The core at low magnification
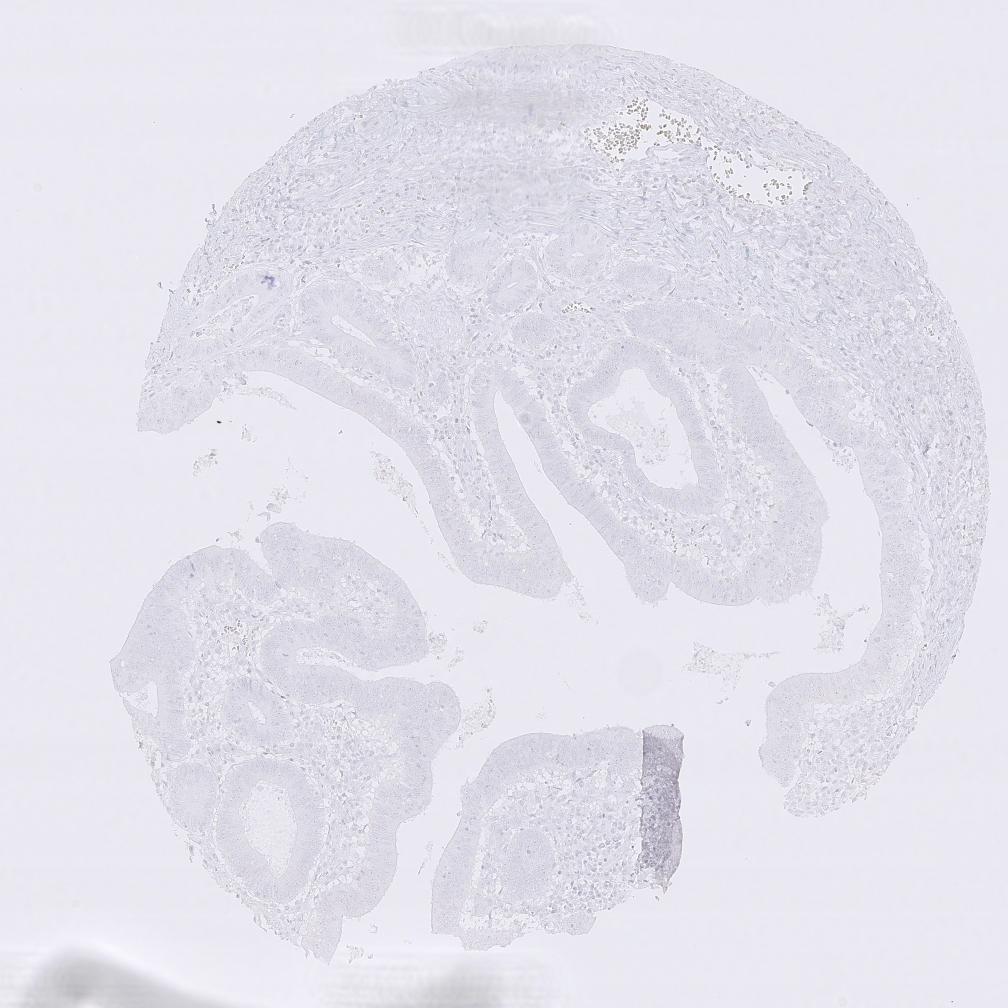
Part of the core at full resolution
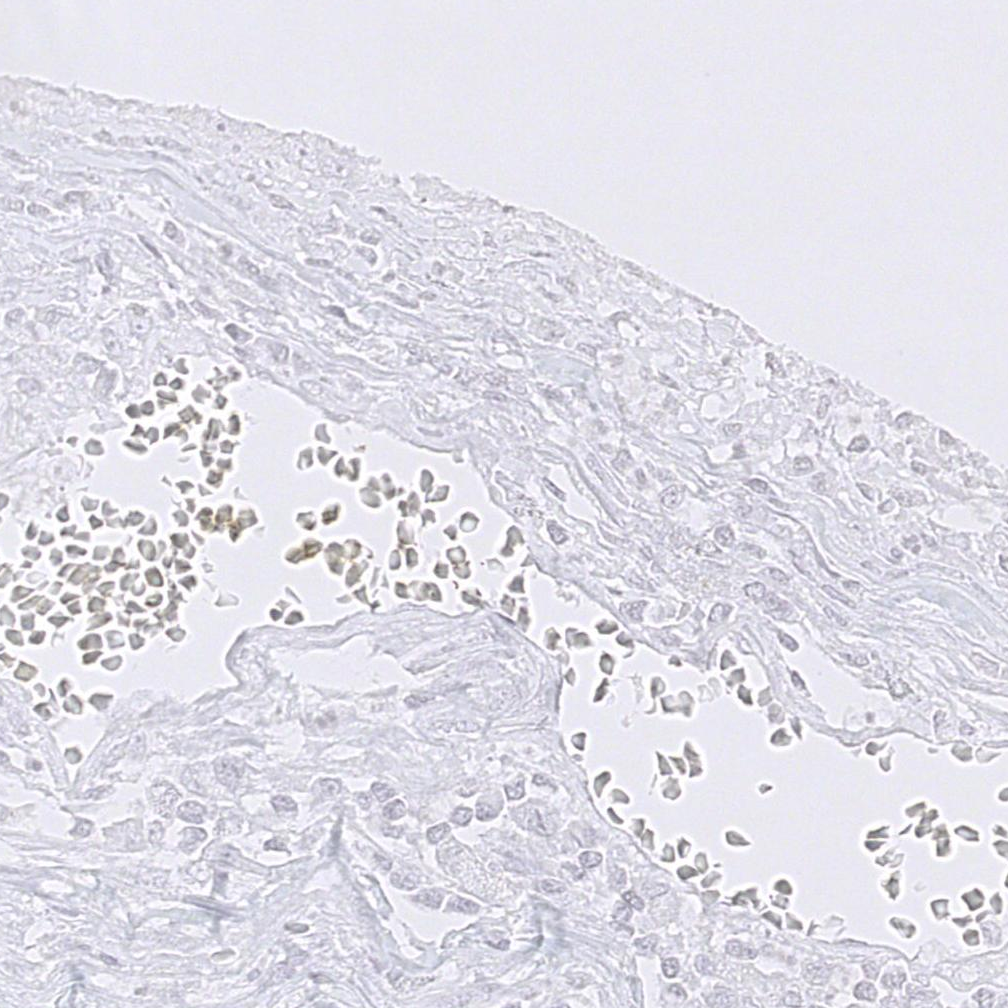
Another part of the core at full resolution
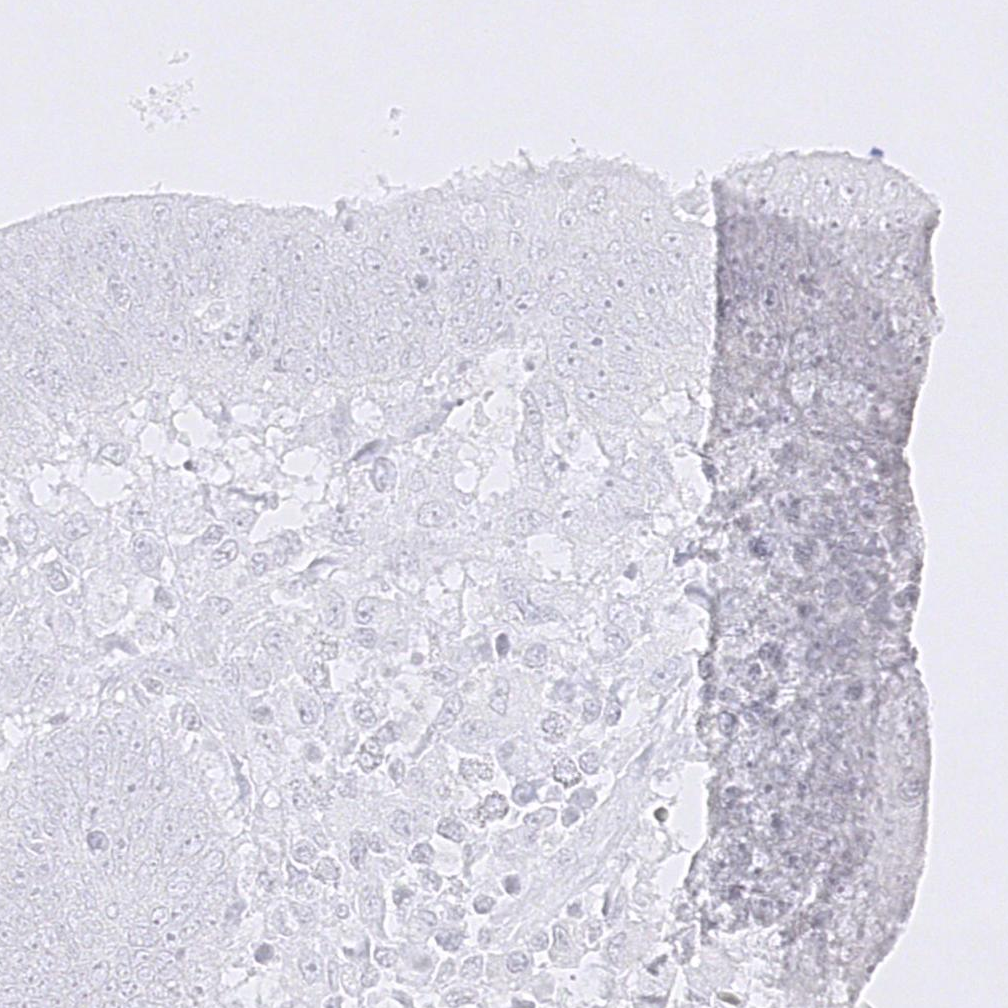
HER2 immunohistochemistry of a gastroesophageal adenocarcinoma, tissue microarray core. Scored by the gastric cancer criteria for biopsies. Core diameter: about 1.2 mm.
HER2 score 0, defined as no membrane staining, or staining in fewer than 5 tumor cells. The result is negative.